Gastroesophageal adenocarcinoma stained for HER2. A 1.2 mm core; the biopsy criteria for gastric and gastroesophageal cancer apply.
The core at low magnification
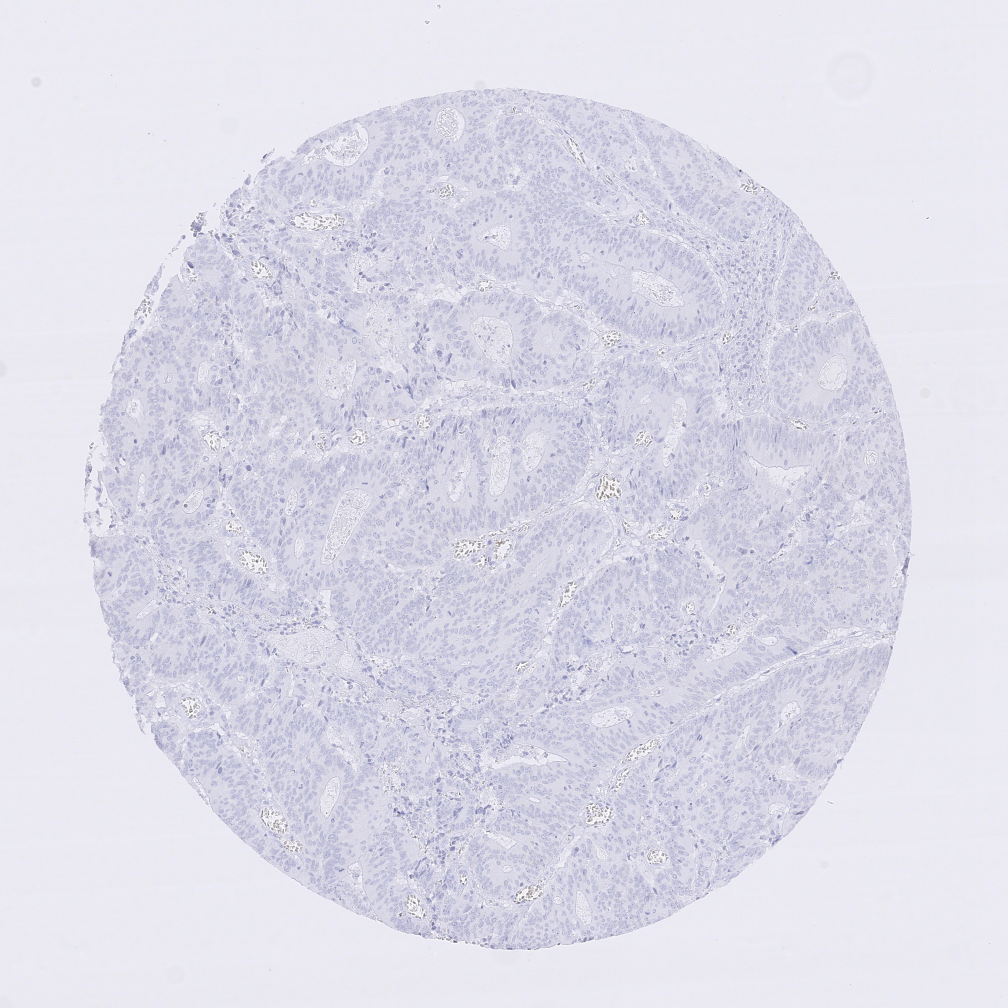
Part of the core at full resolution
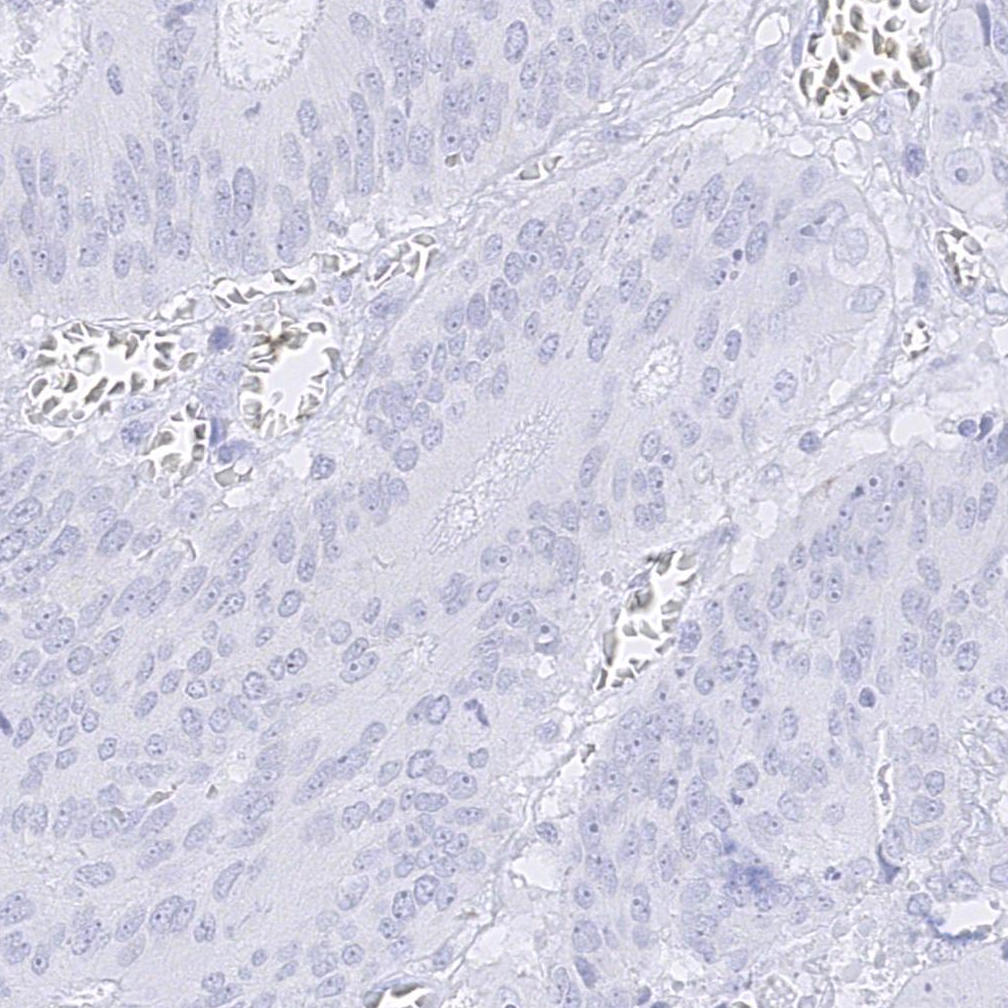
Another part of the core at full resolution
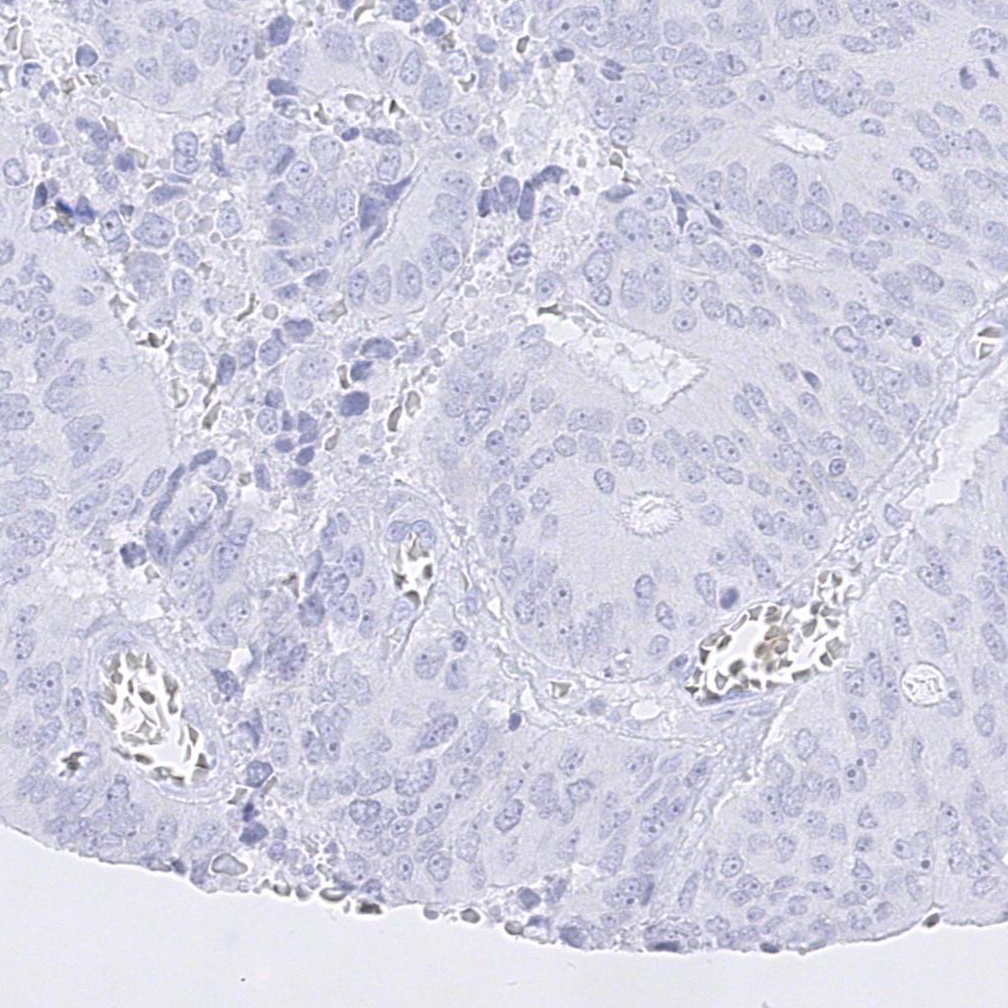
HER2 IHC score: 0
Interpretation: negative